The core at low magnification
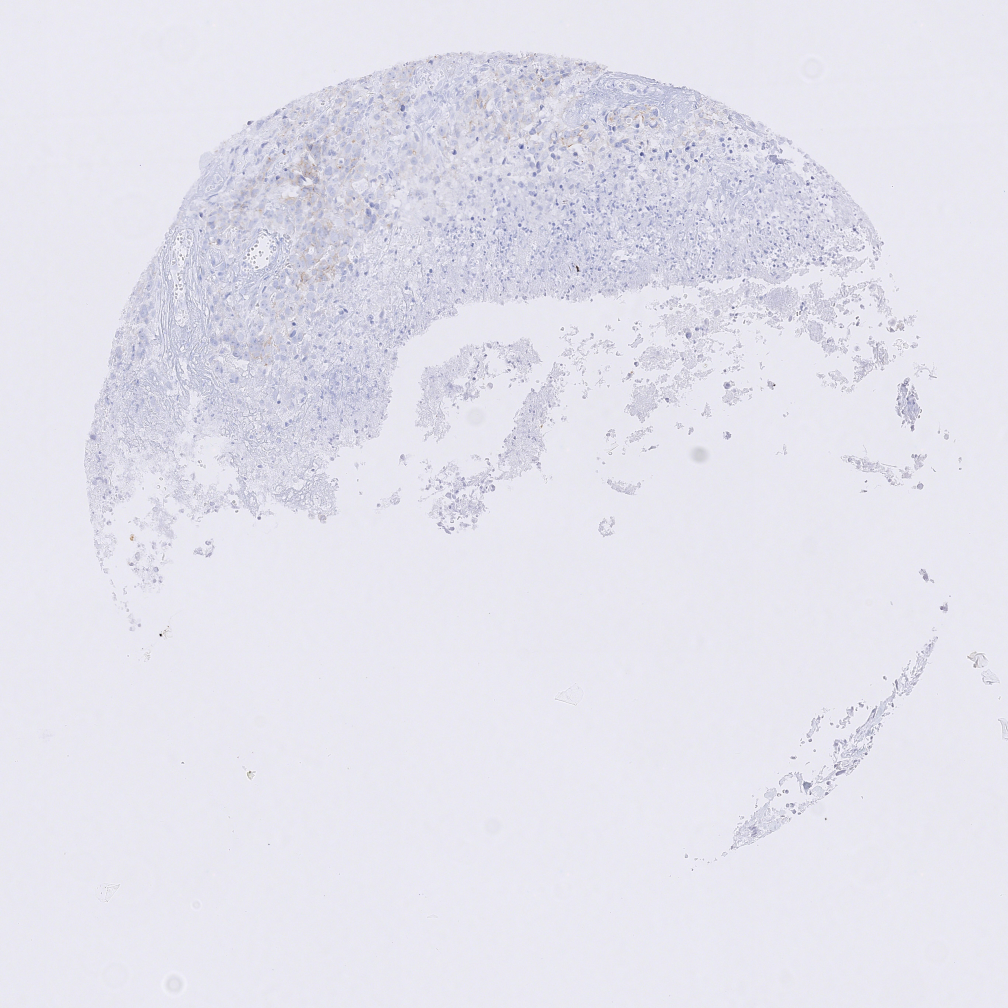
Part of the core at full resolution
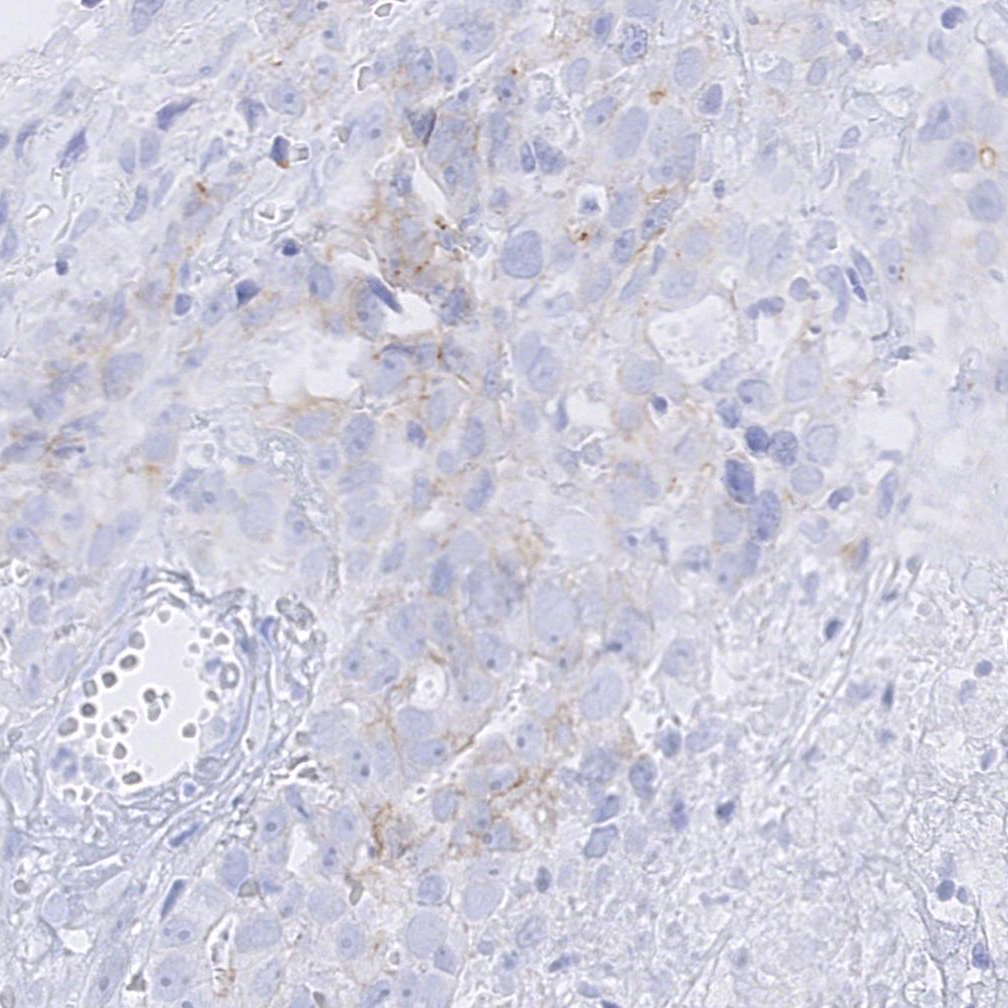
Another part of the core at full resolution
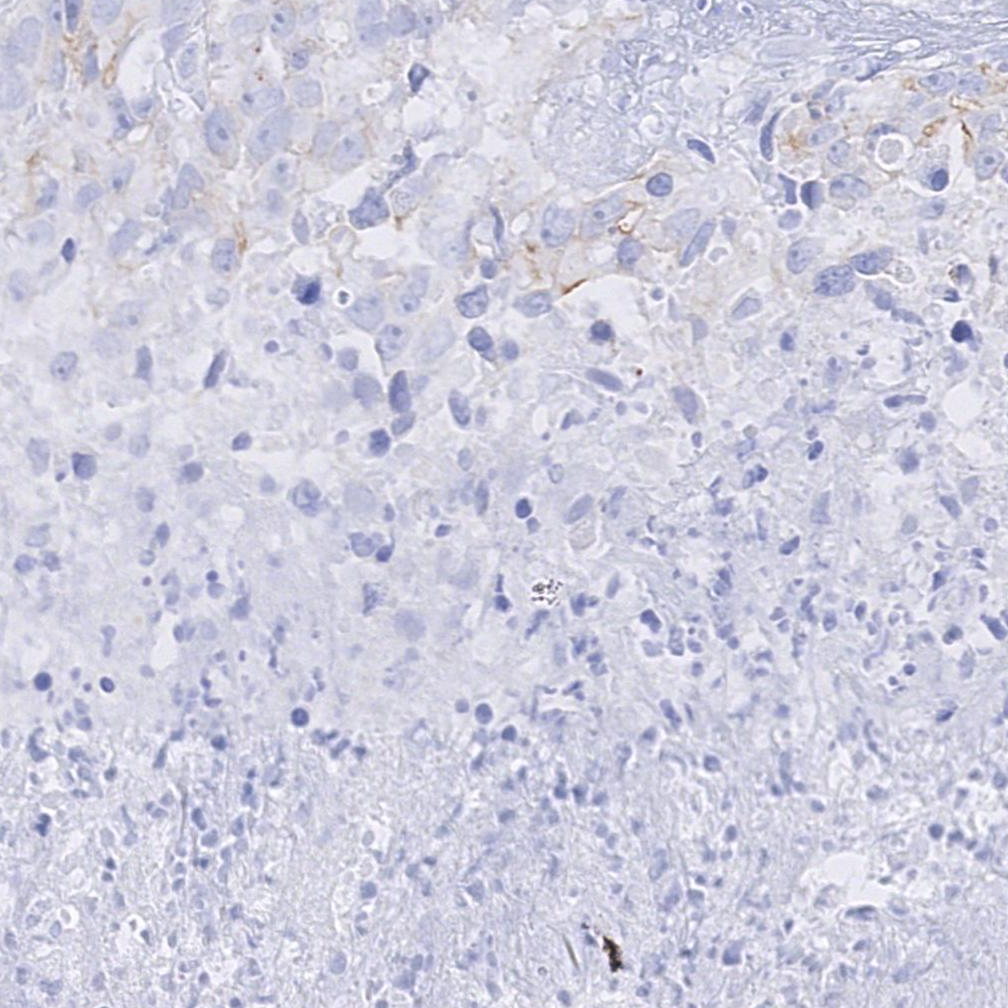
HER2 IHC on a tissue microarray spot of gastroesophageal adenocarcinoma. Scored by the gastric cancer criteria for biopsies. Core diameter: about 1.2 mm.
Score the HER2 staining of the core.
IHC score 2+, equivocal.
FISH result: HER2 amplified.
Final HER2 status: positive.